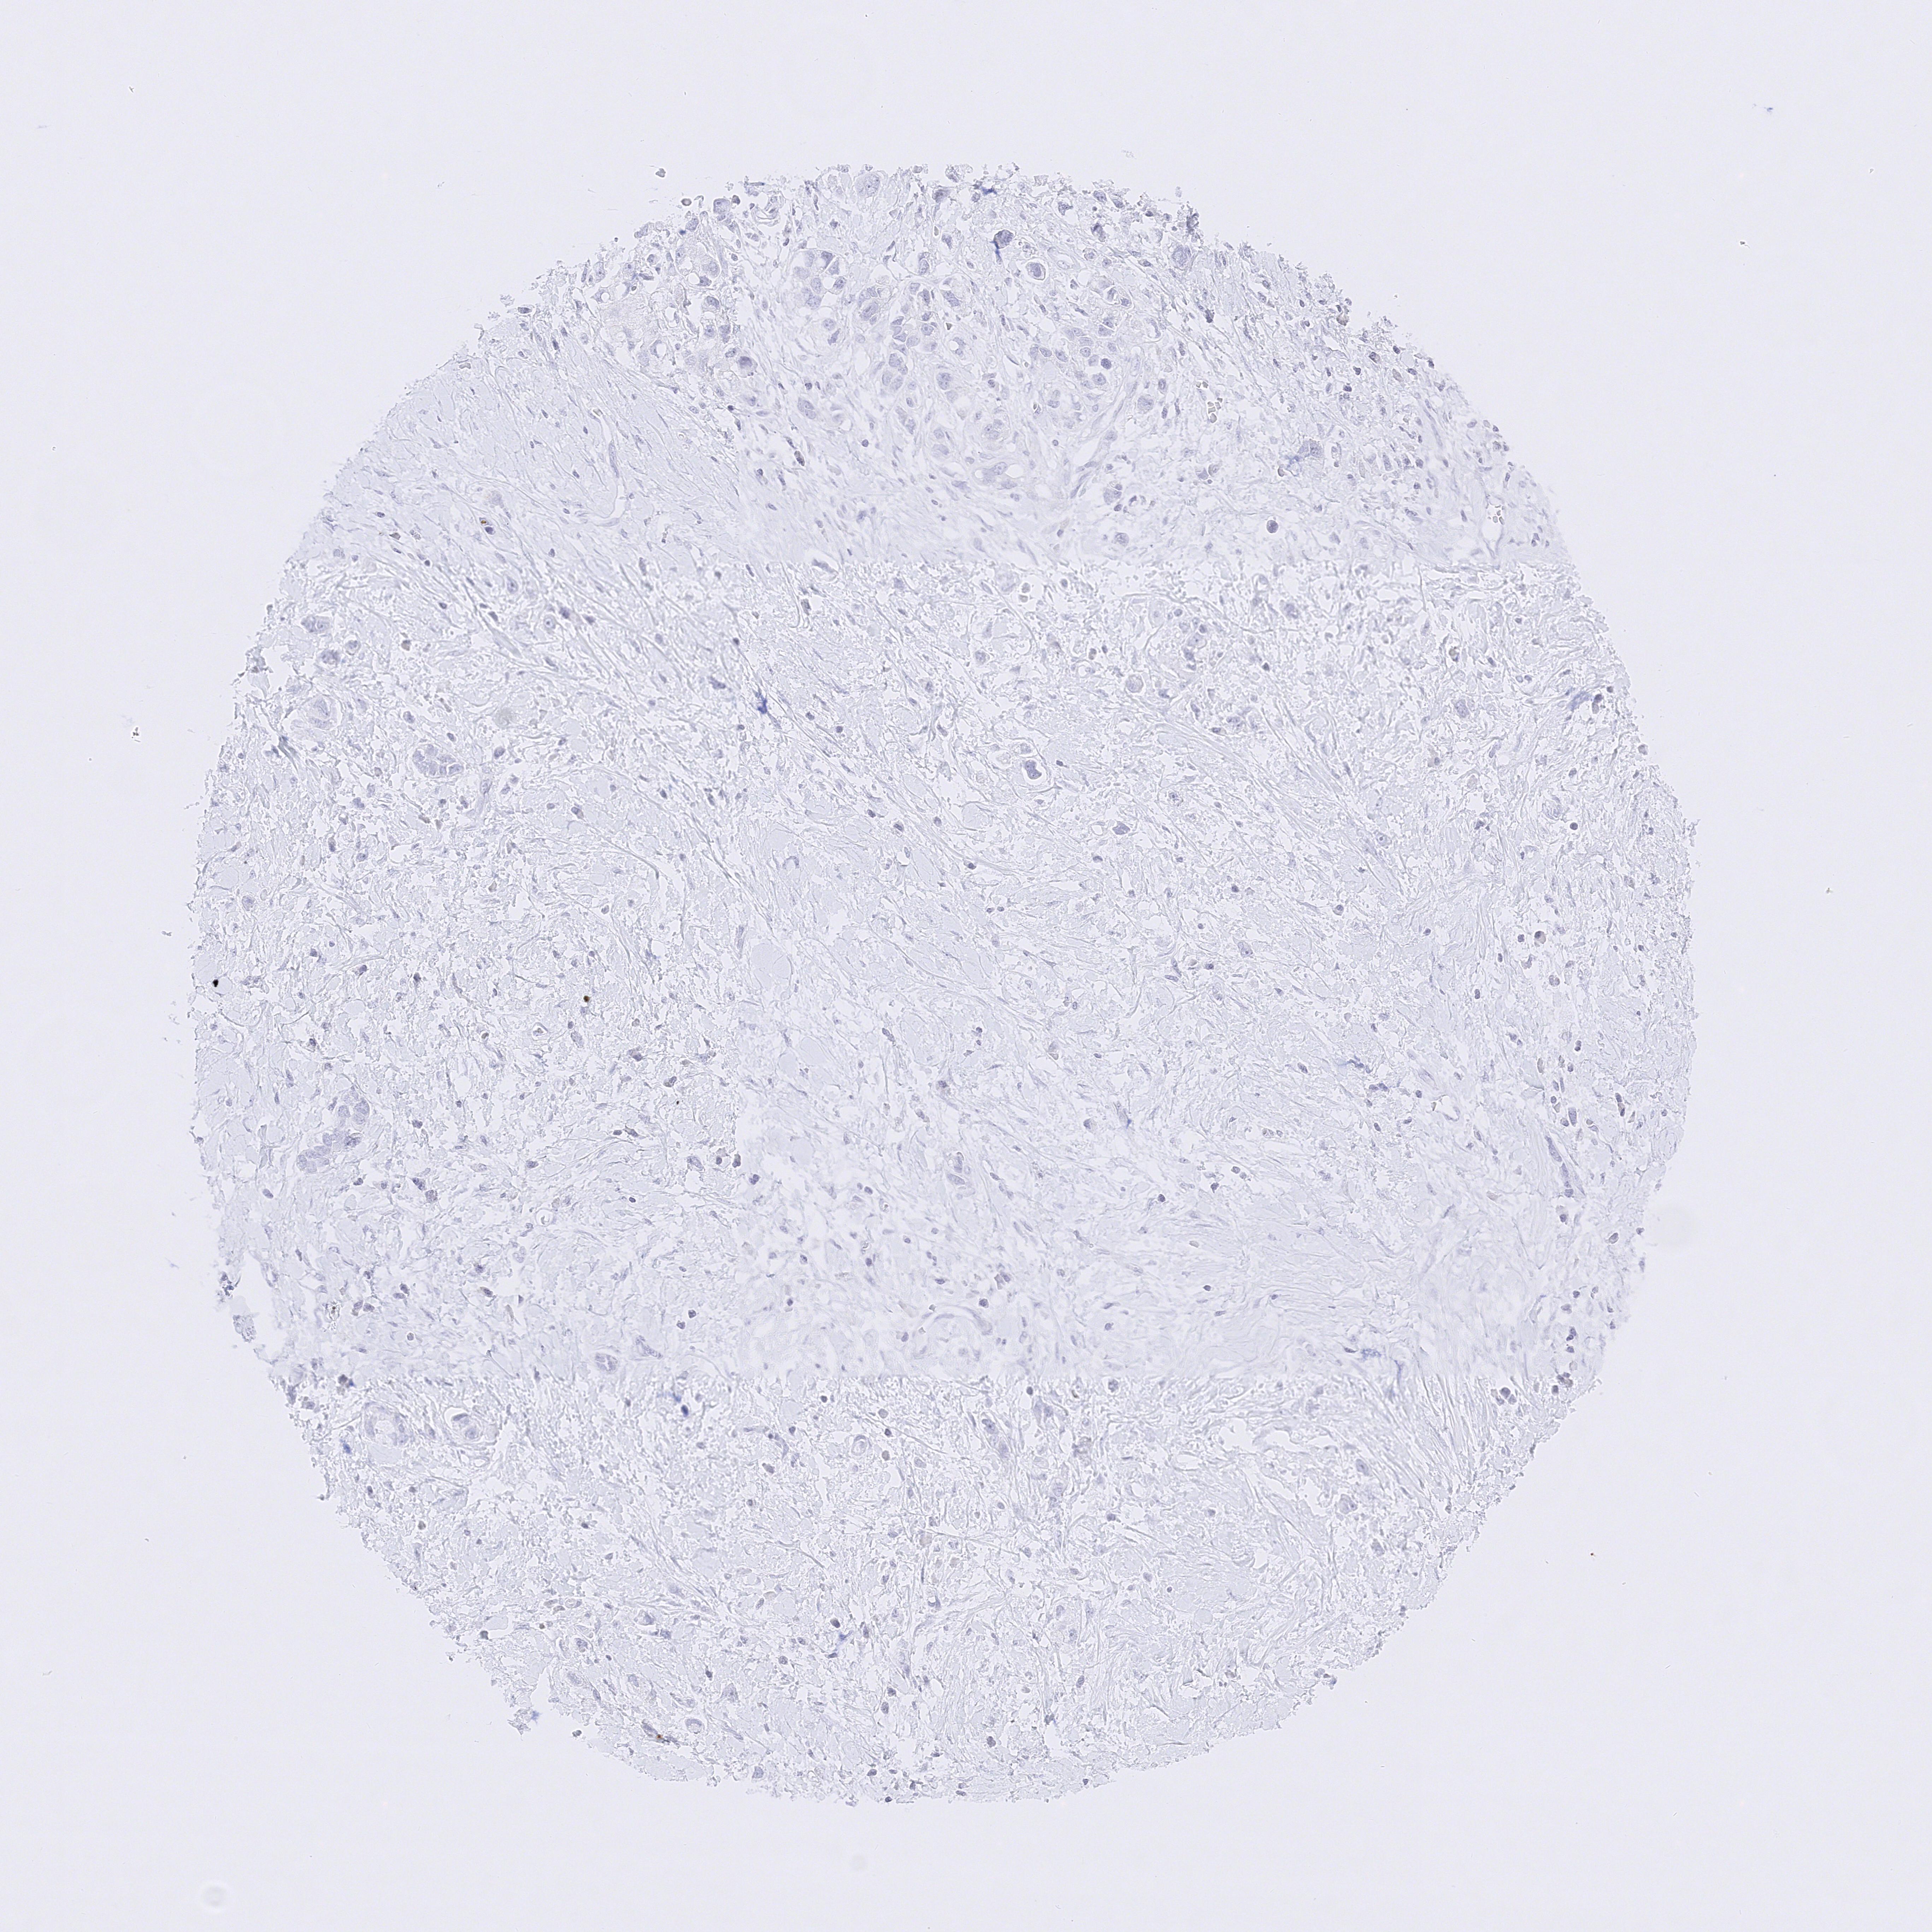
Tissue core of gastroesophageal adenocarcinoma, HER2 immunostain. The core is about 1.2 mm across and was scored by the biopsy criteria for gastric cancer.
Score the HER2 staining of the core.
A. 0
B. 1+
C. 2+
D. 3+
A. 0